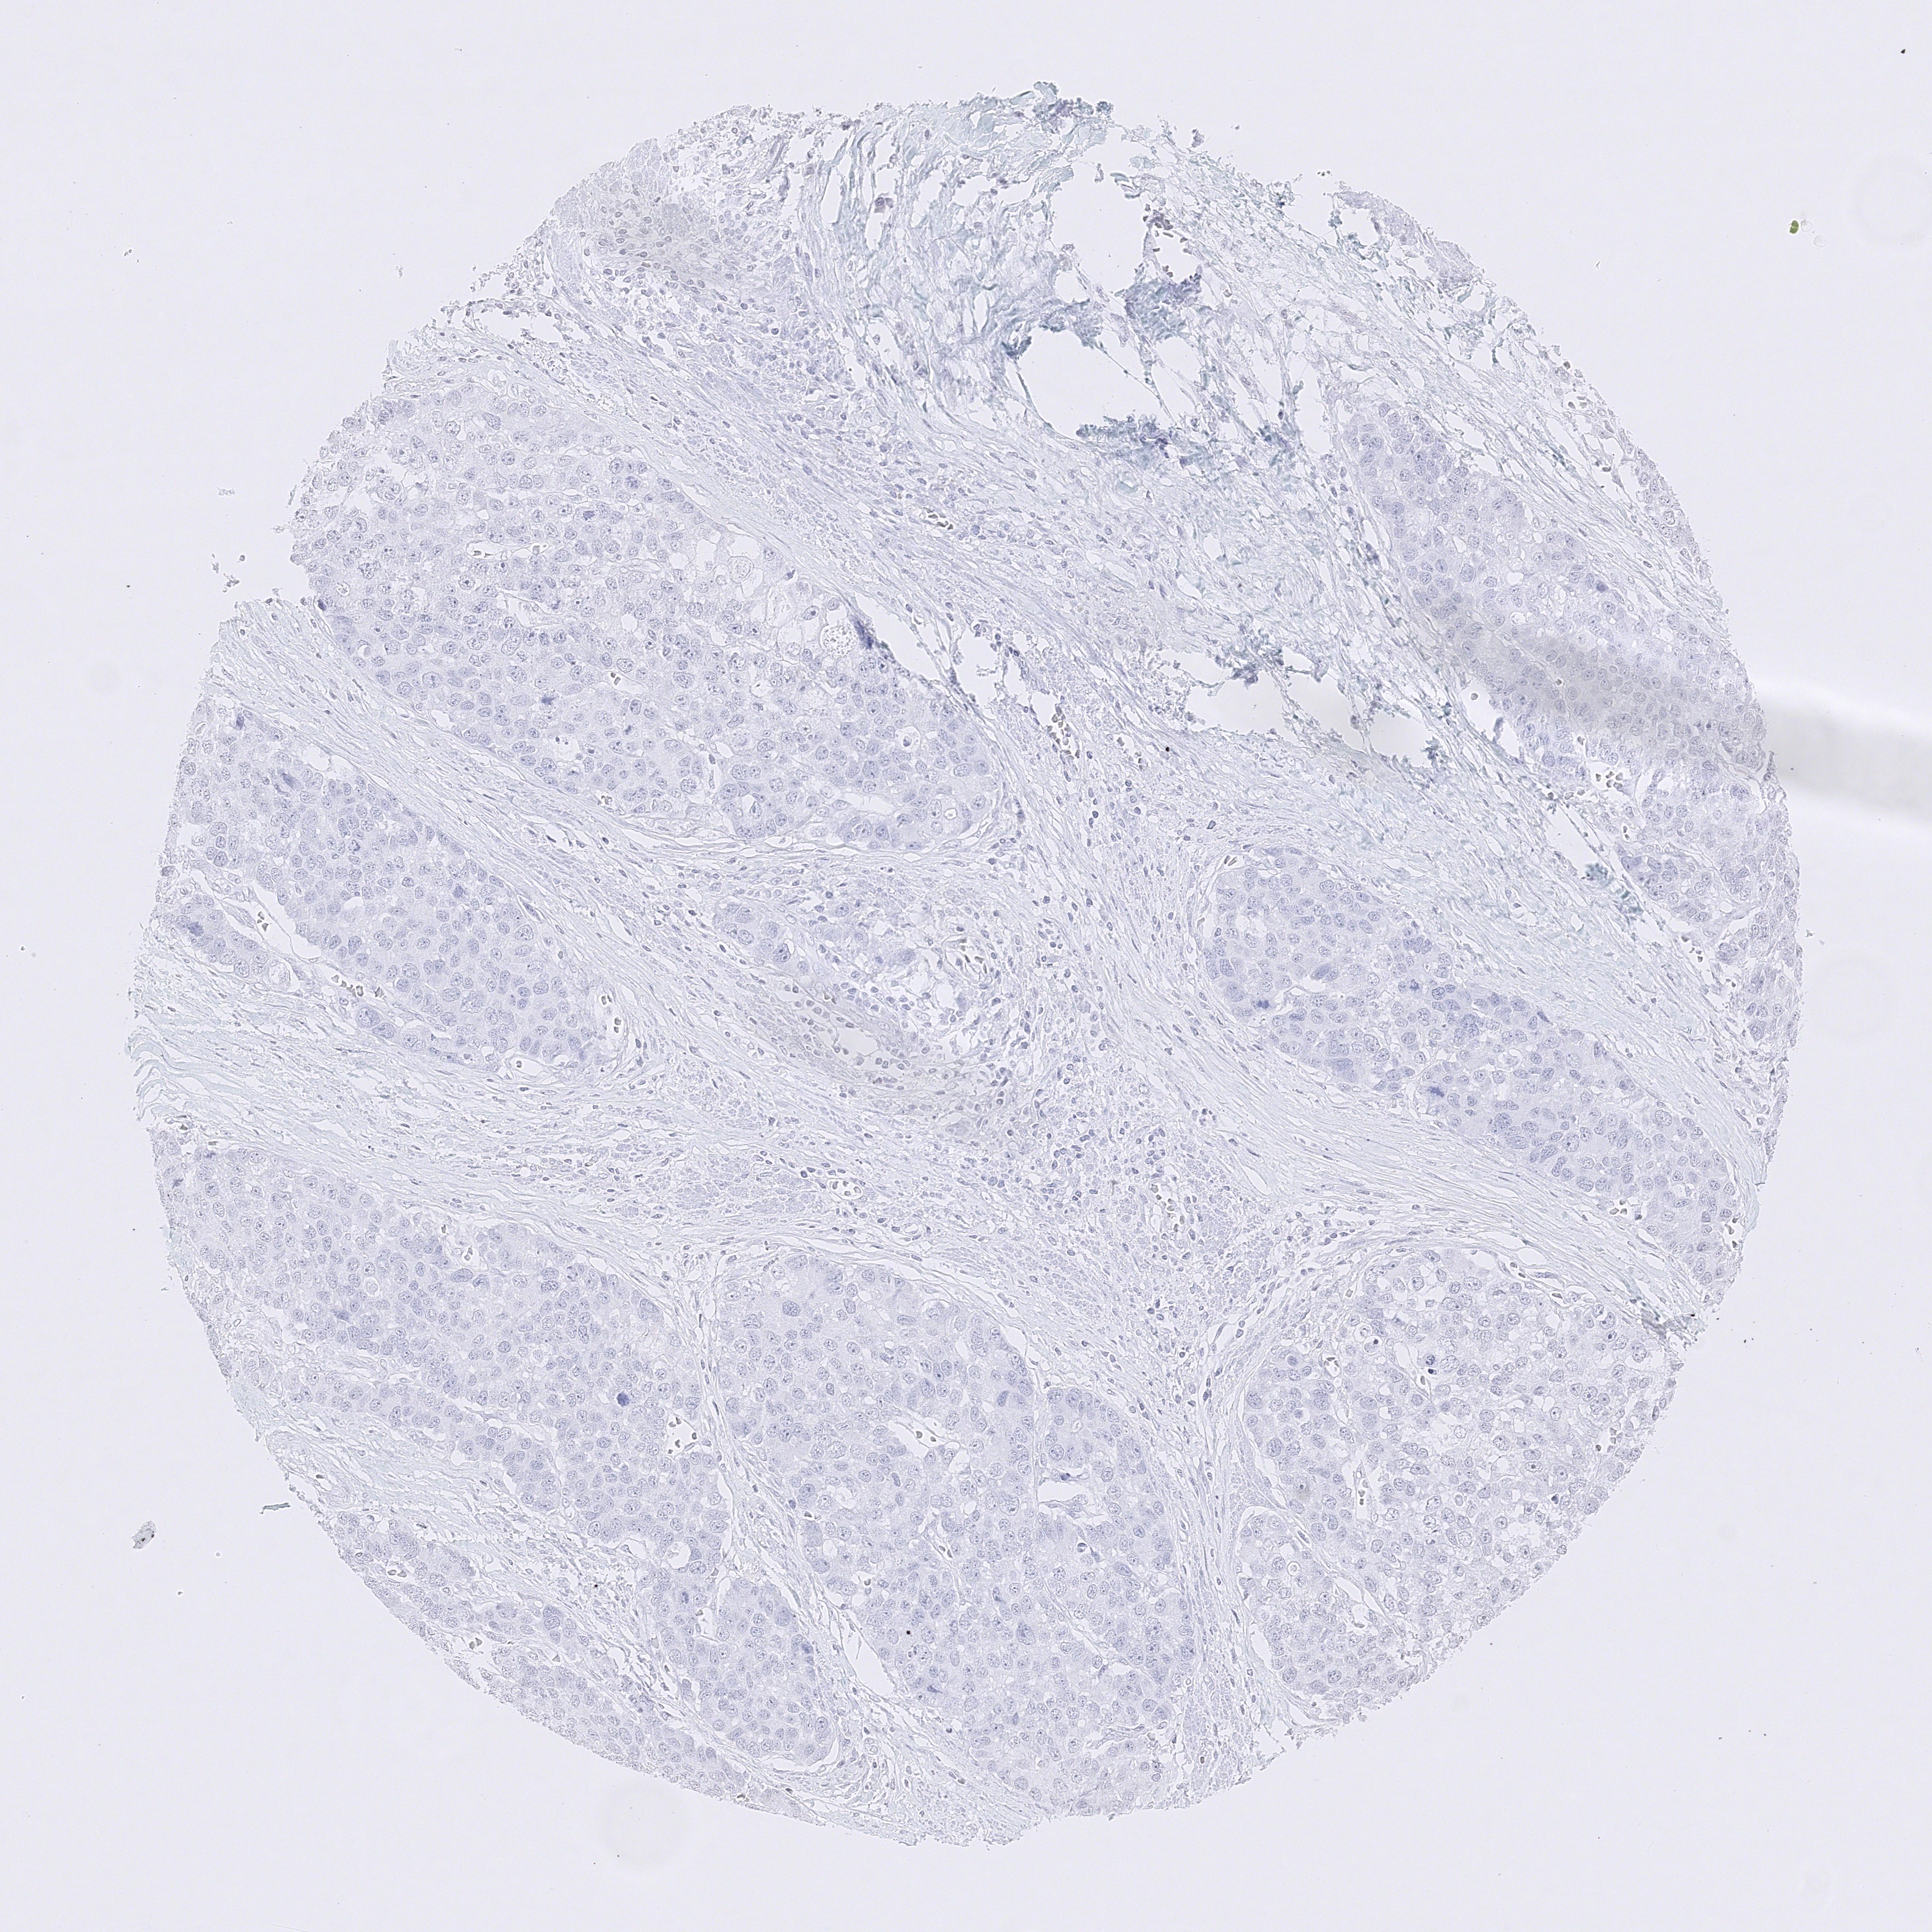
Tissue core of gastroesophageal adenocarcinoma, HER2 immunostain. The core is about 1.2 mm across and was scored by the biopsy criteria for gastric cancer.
IHC score: 0
Interpretation: negative